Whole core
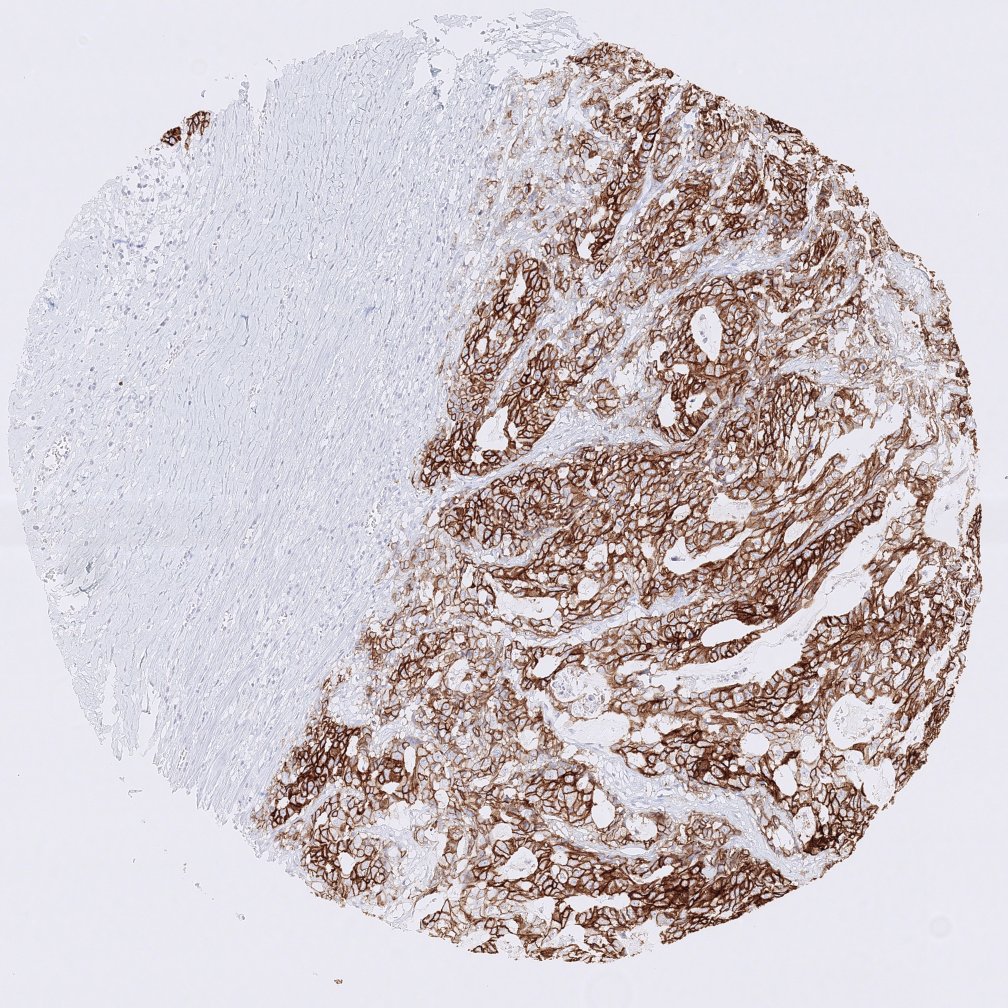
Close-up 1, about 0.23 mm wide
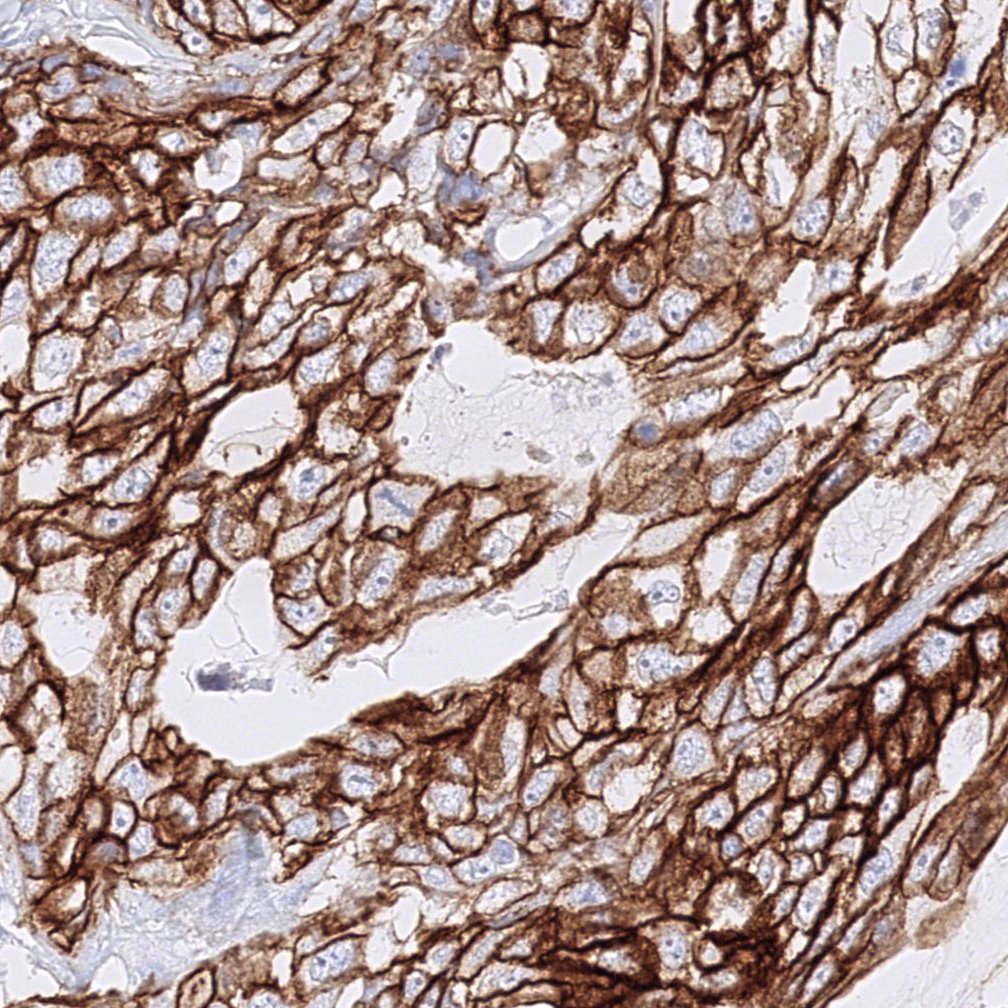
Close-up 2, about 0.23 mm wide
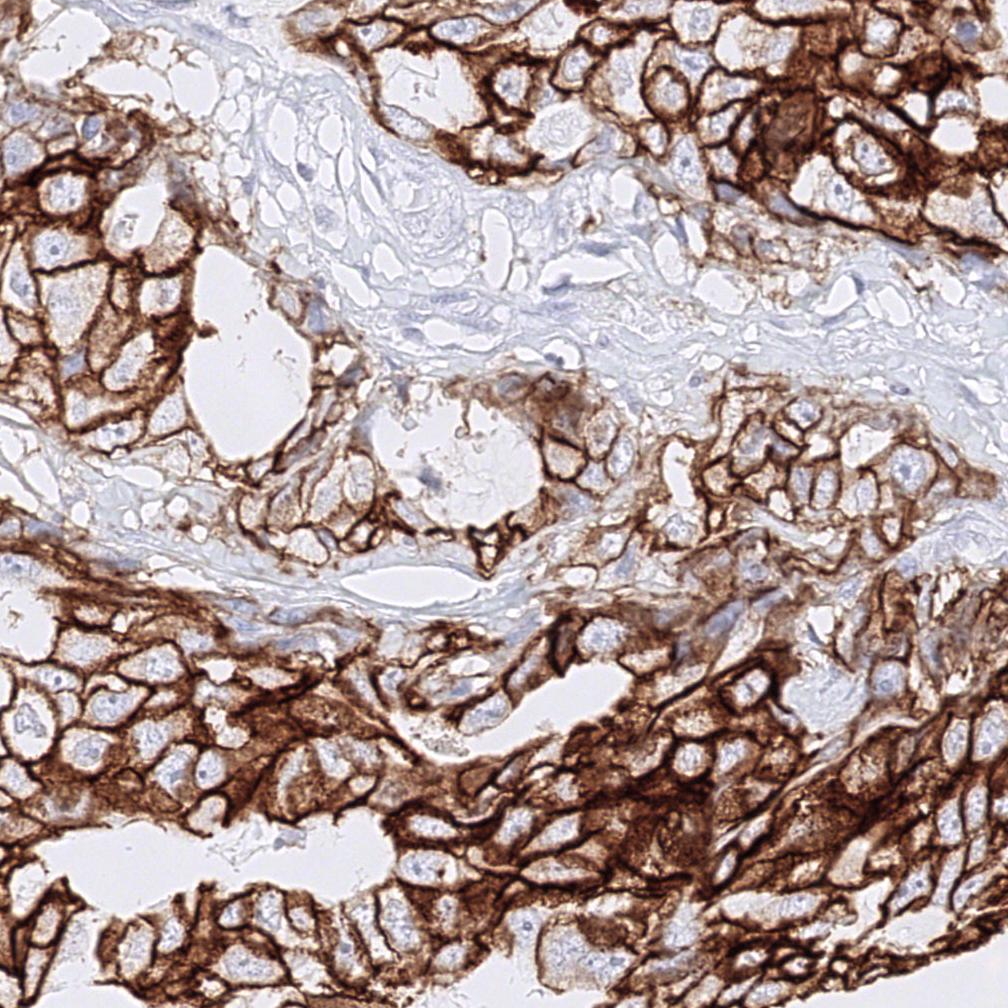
HER2 immunohistochemistry of a gastroesophageal adenocarcinoma, tissue microarray core.
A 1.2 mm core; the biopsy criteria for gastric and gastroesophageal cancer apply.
{"her2_score": "3+", "interpretation": "positive"}